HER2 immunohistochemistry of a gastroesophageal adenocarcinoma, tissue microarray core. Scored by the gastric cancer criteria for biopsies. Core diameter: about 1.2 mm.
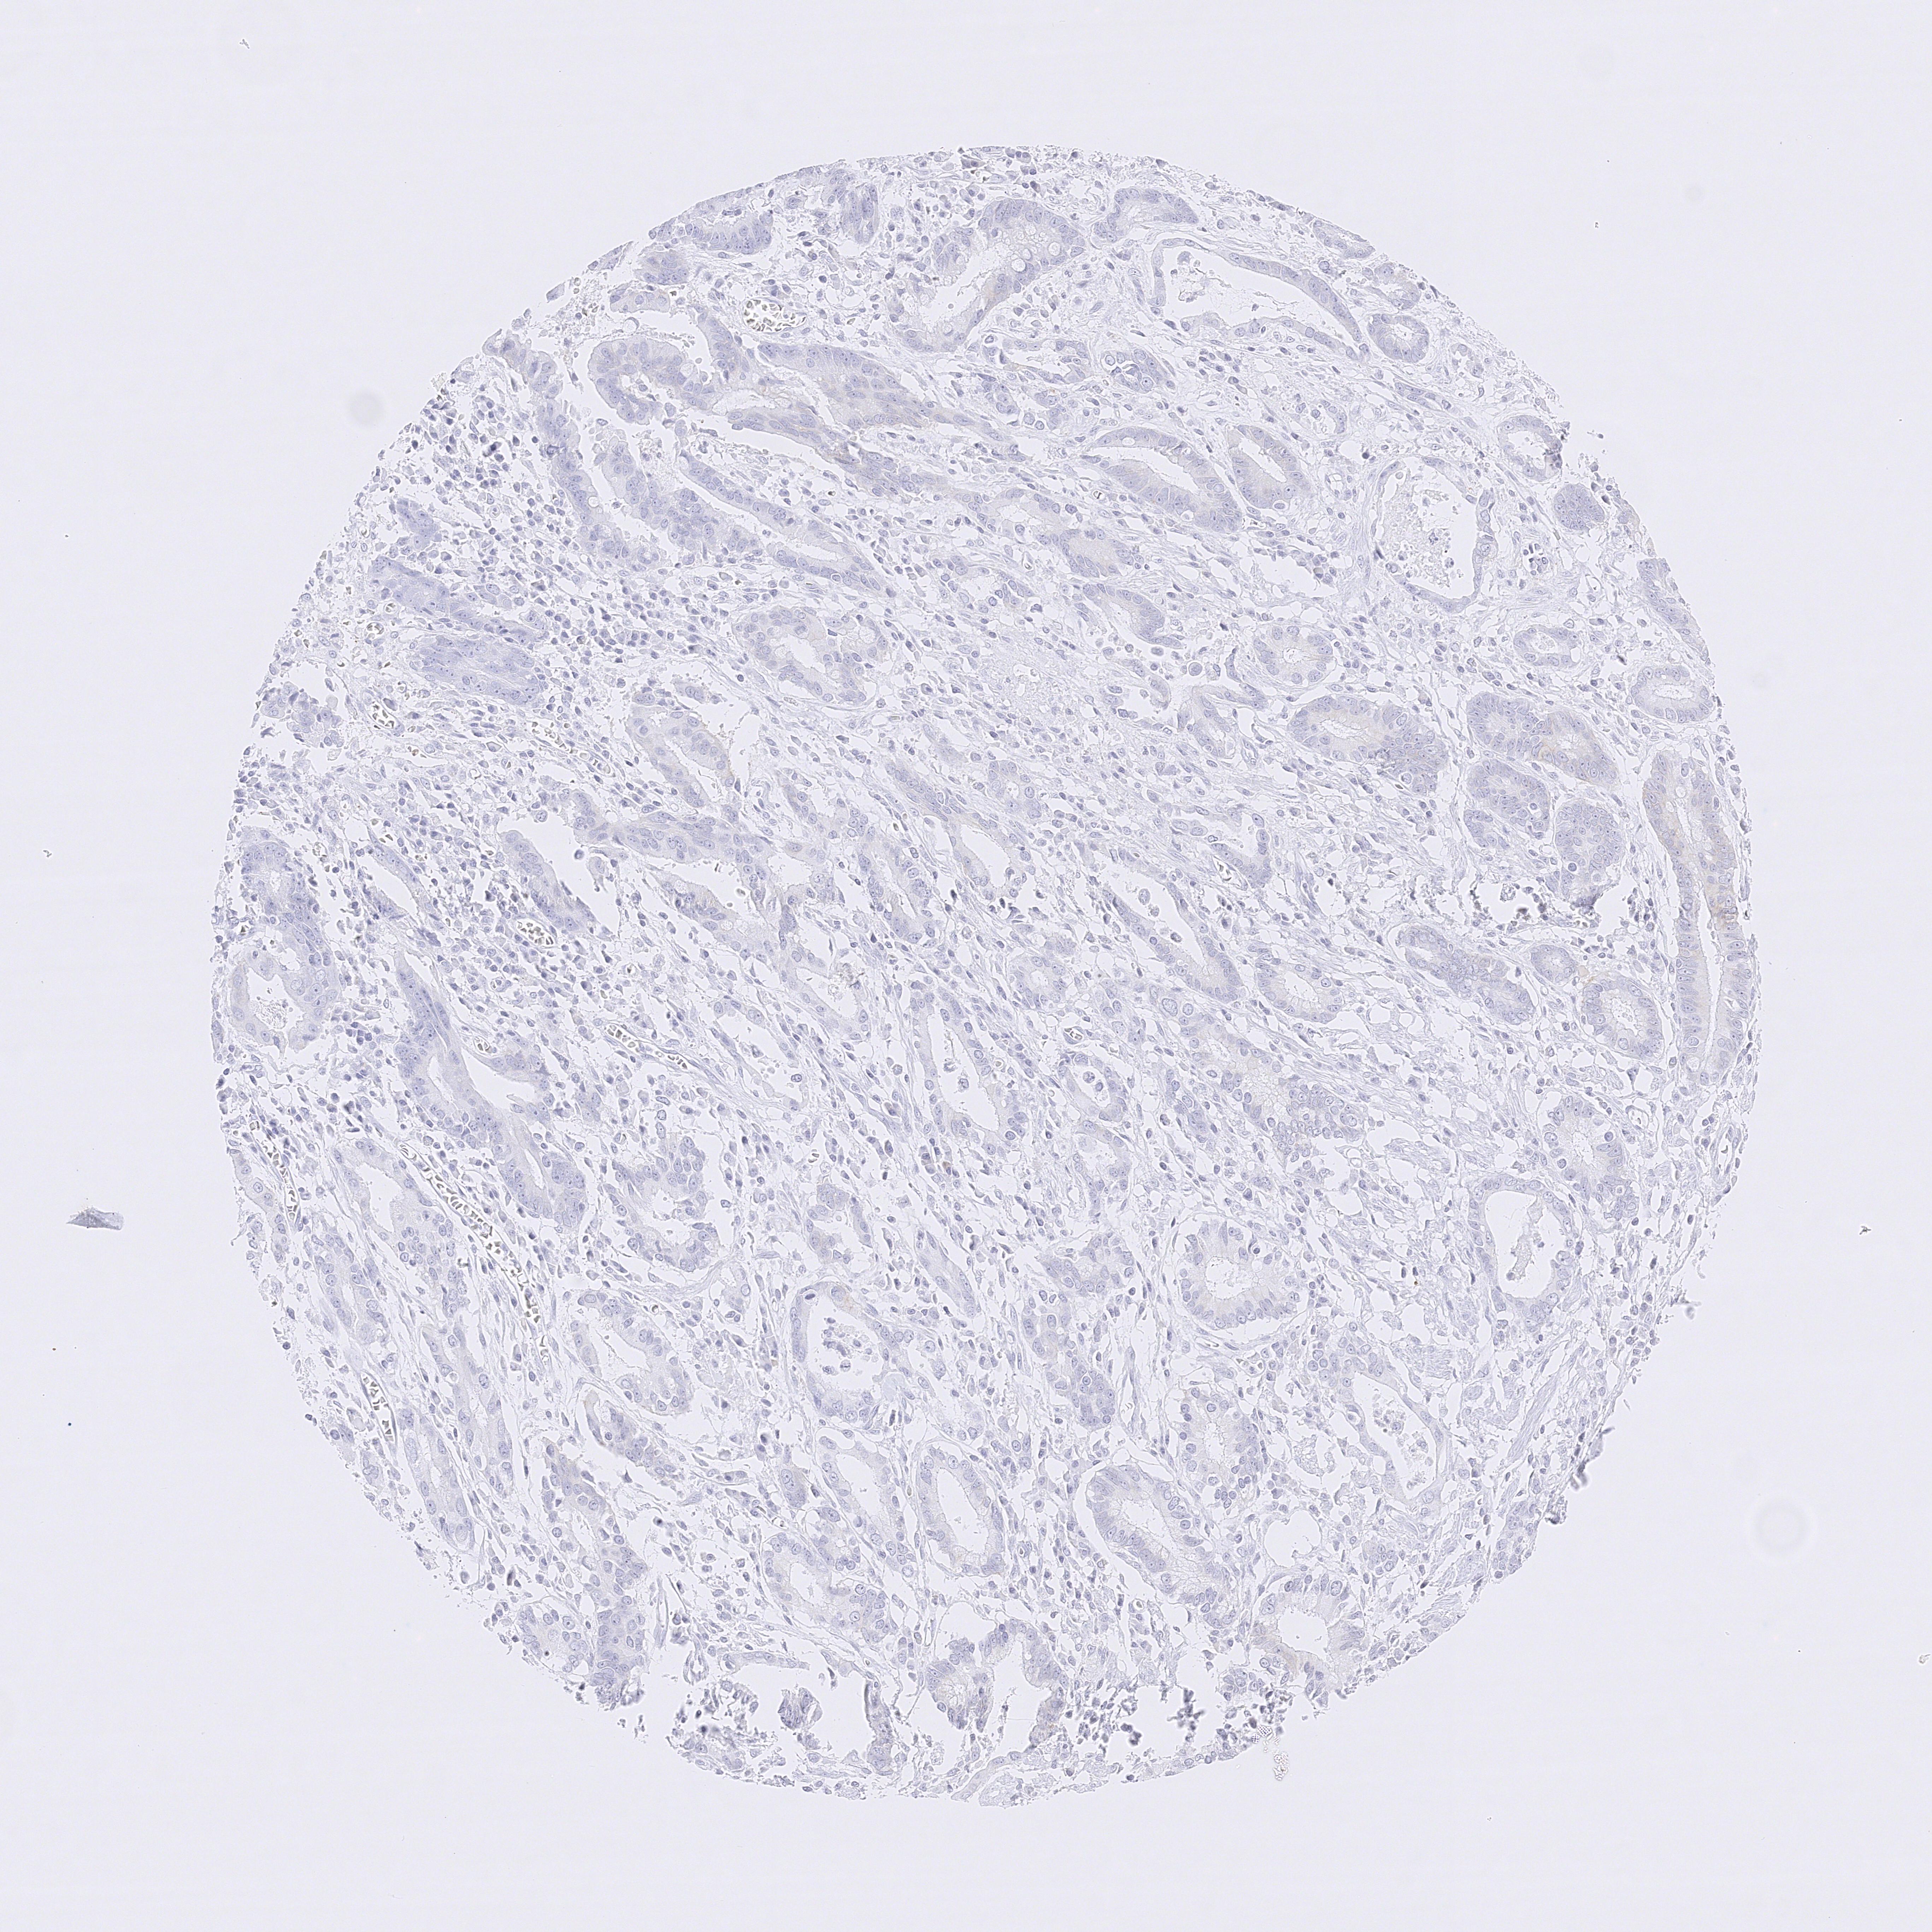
IHC score: 0 (negative).